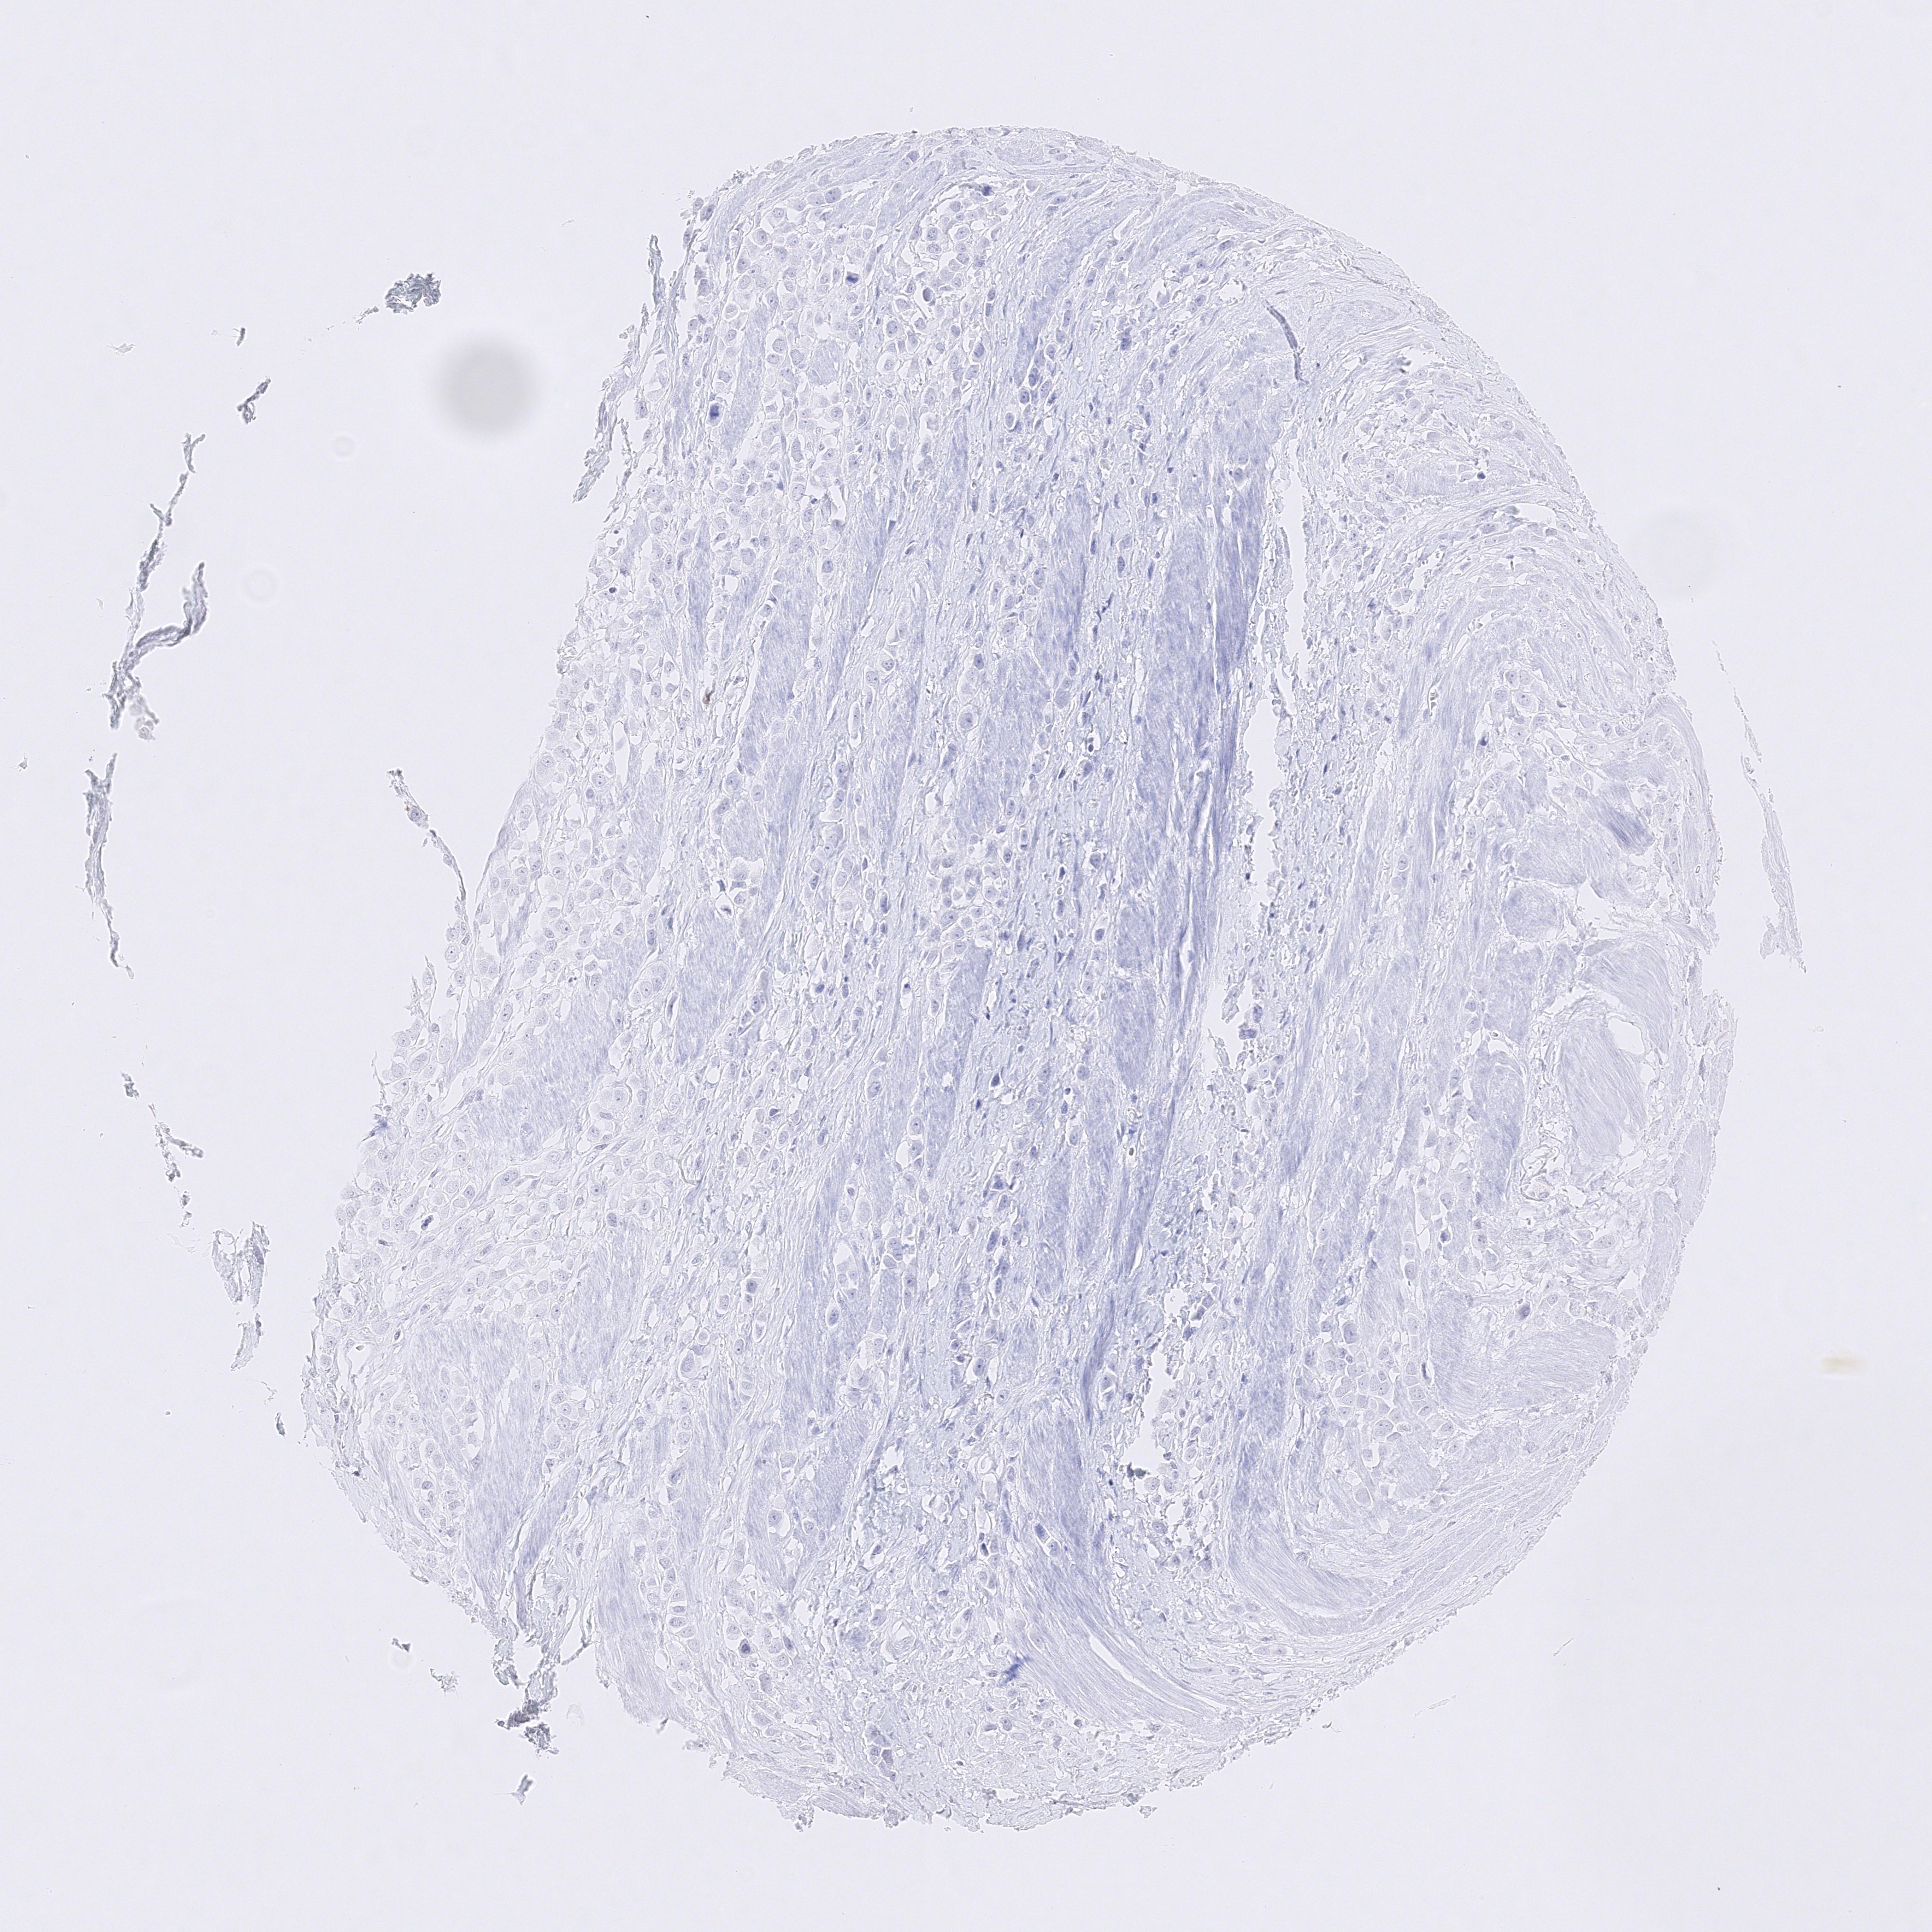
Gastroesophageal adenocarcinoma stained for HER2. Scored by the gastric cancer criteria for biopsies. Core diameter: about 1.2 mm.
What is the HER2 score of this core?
Negative for HER2 by immunohistochemistry (score 0).